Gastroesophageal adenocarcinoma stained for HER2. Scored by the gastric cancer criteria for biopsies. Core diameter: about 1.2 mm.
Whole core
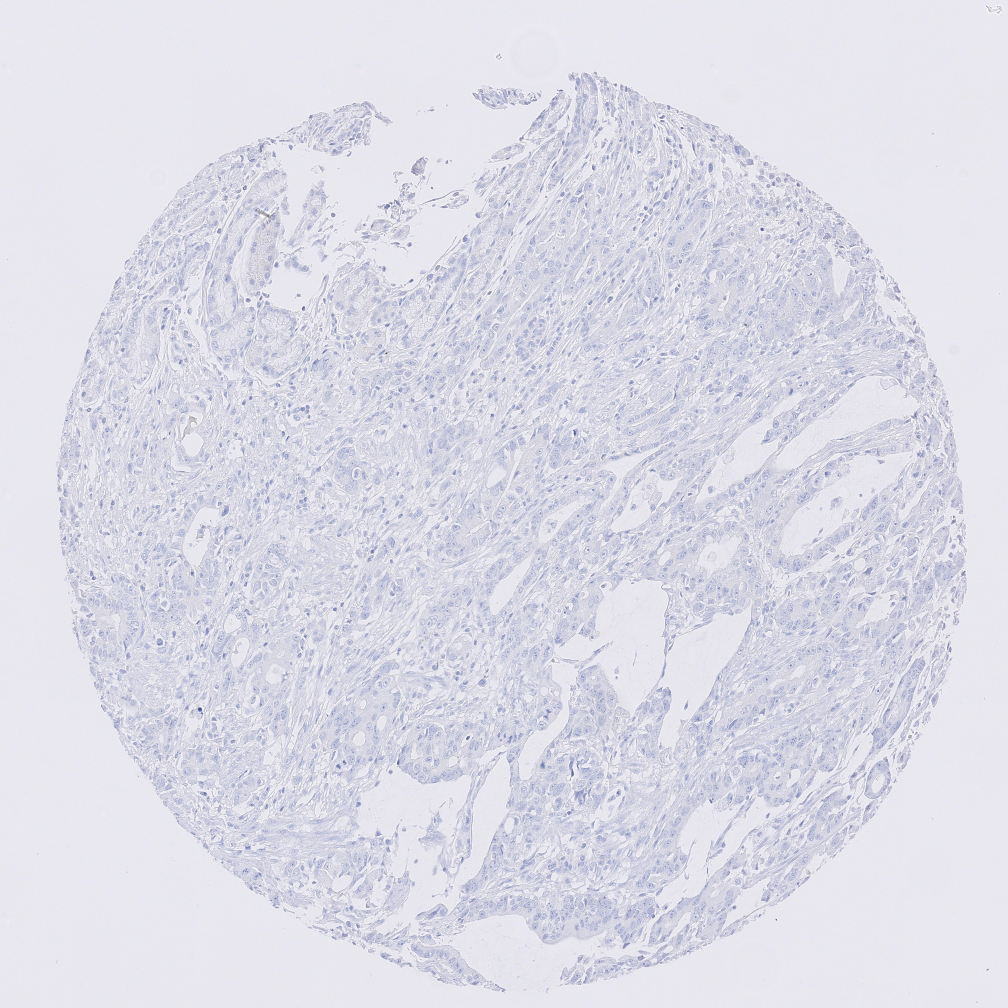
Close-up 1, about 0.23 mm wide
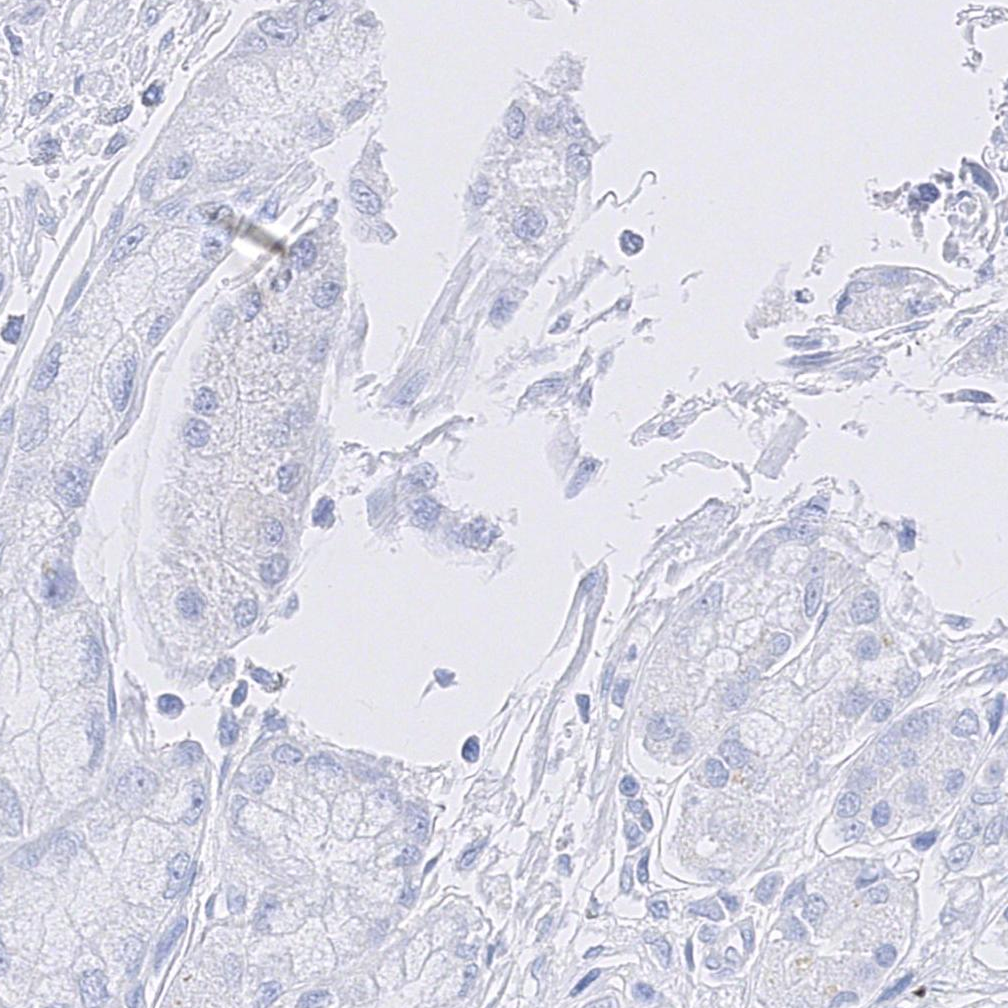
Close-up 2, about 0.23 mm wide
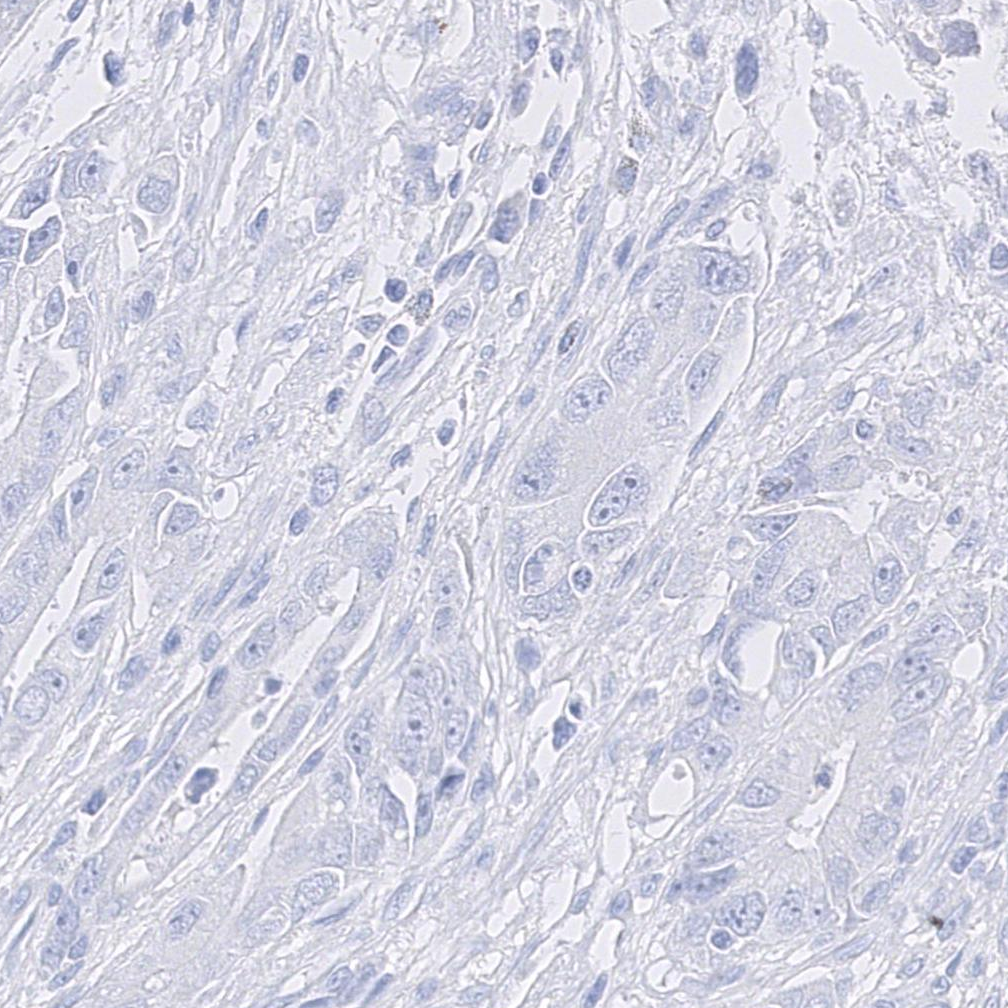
HER2 score: 0
Interpretation: negative